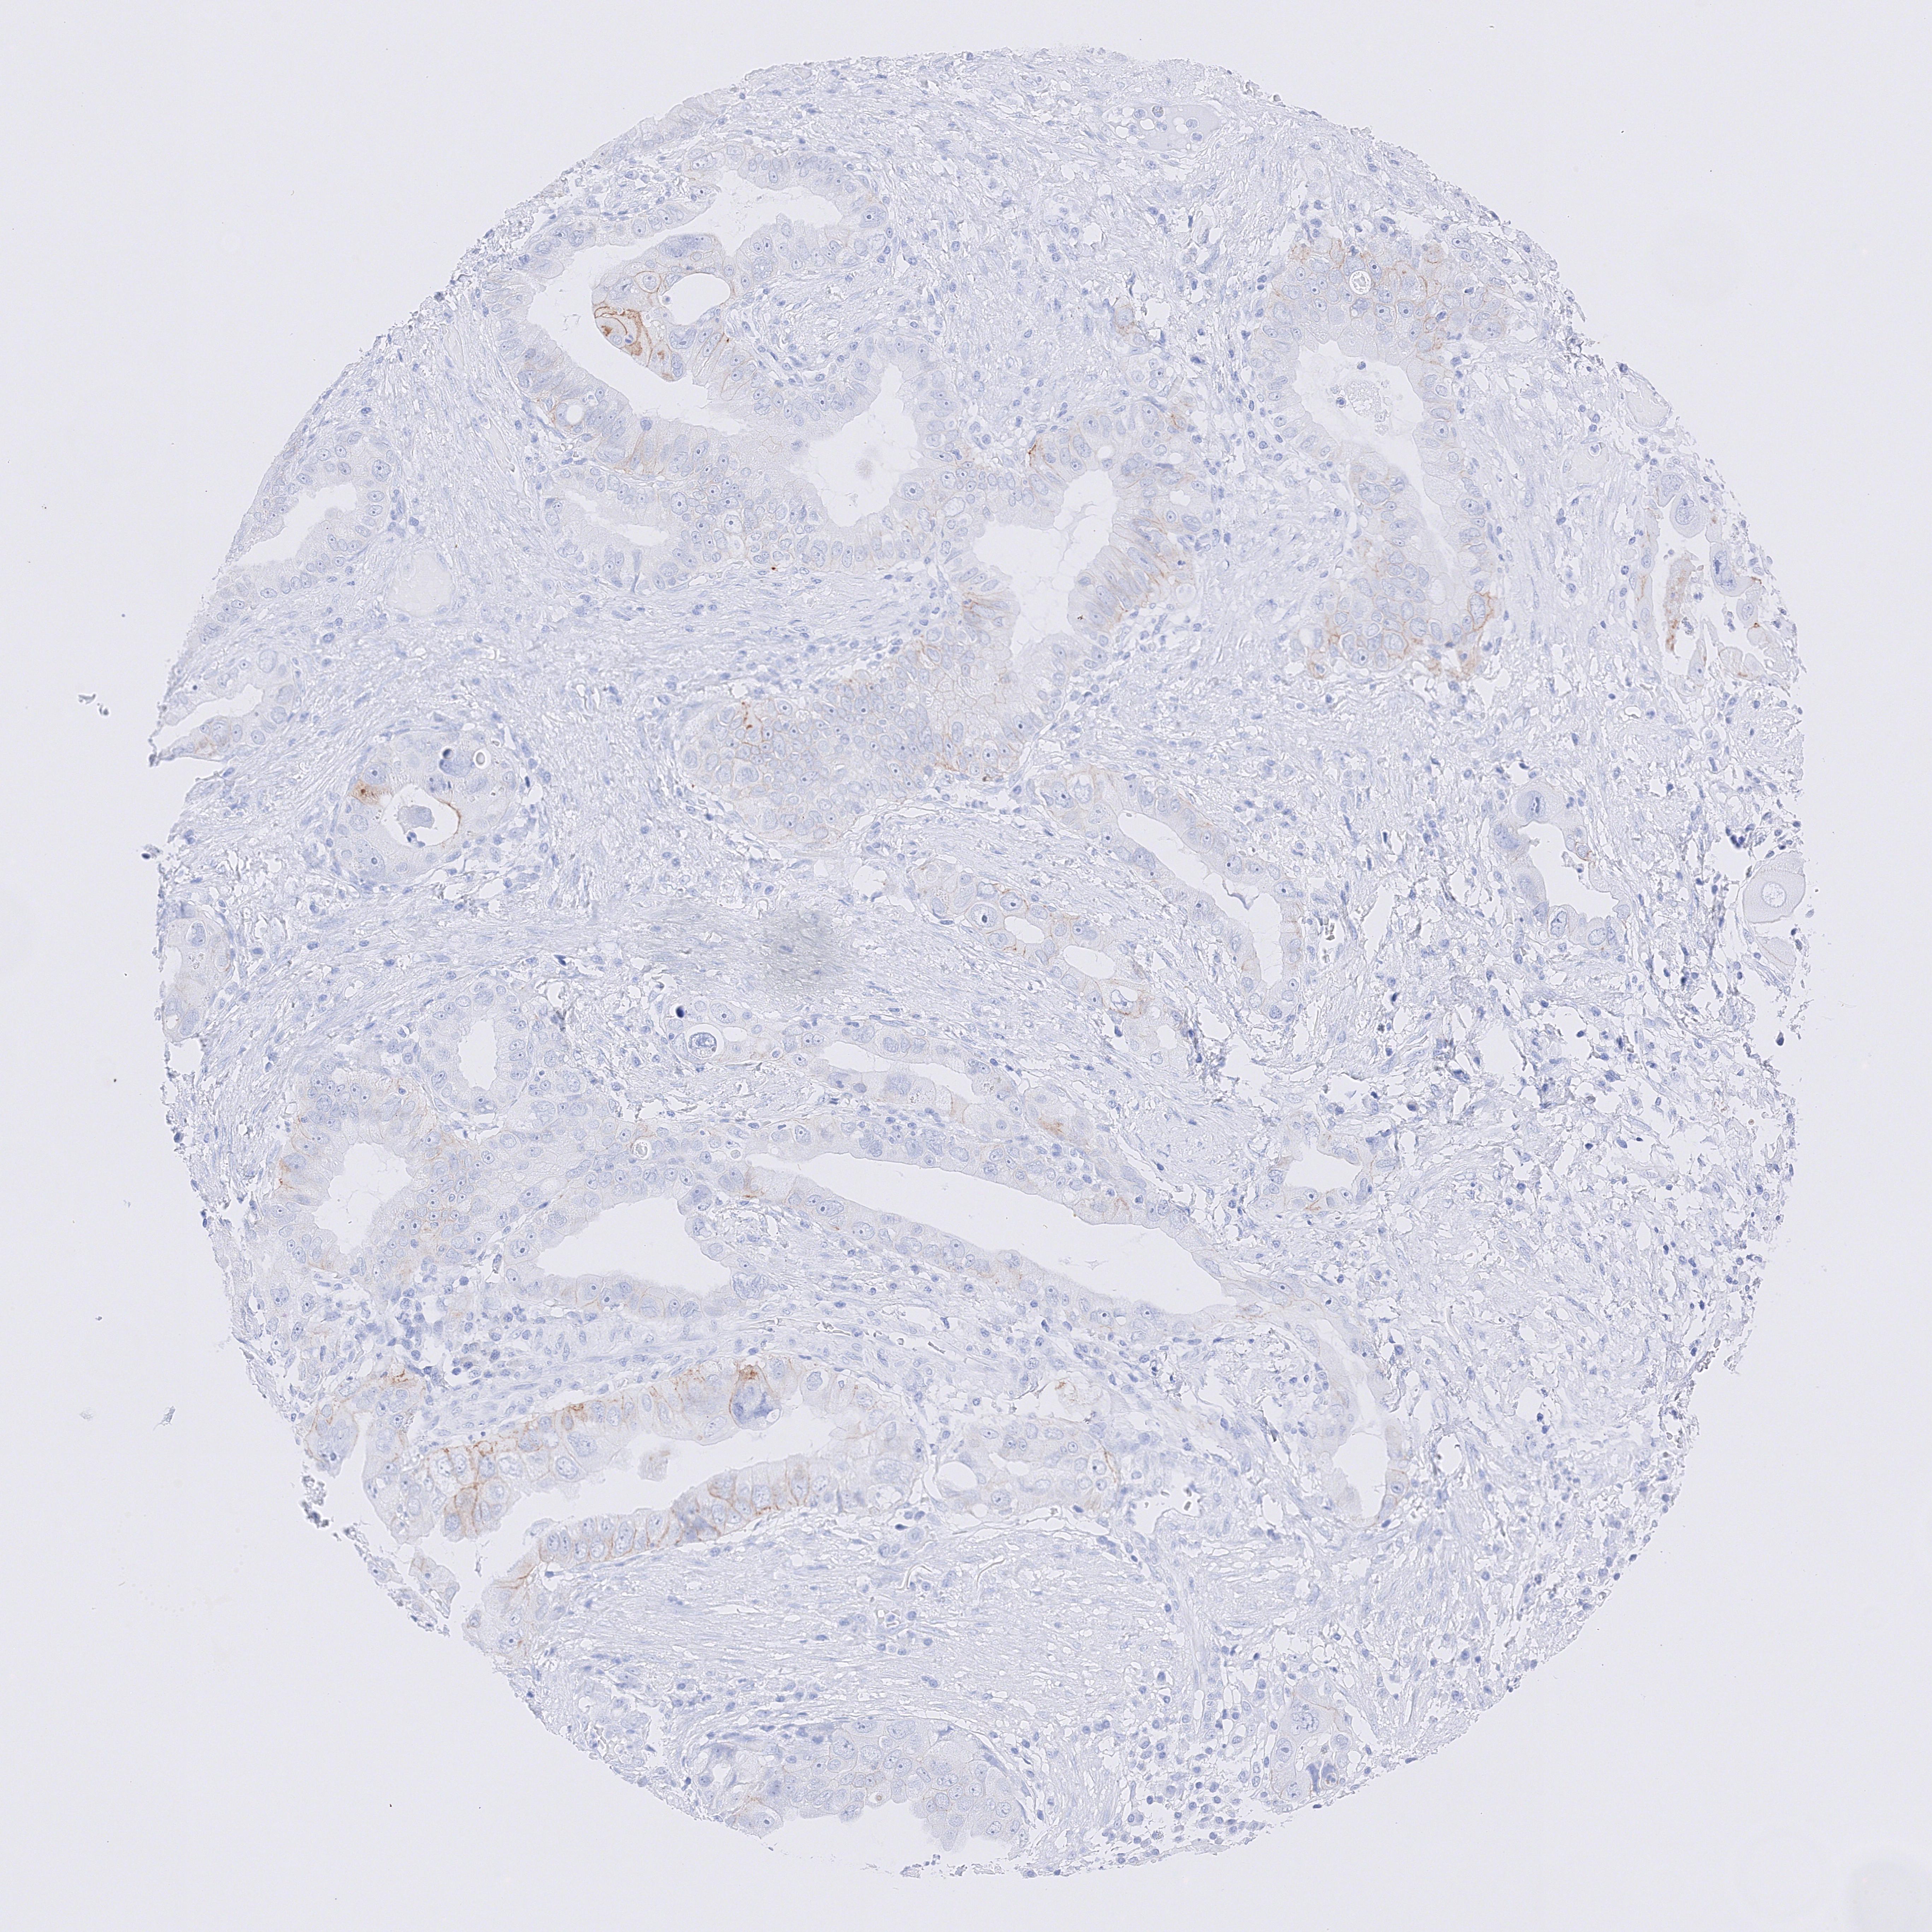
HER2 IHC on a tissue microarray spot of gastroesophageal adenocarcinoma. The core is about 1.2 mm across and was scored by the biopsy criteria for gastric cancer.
IHC score: 2+
Interpretation: equivocal
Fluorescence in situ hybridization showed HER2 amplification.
IHC 2+ with this result gives a final HER2 status of positive.